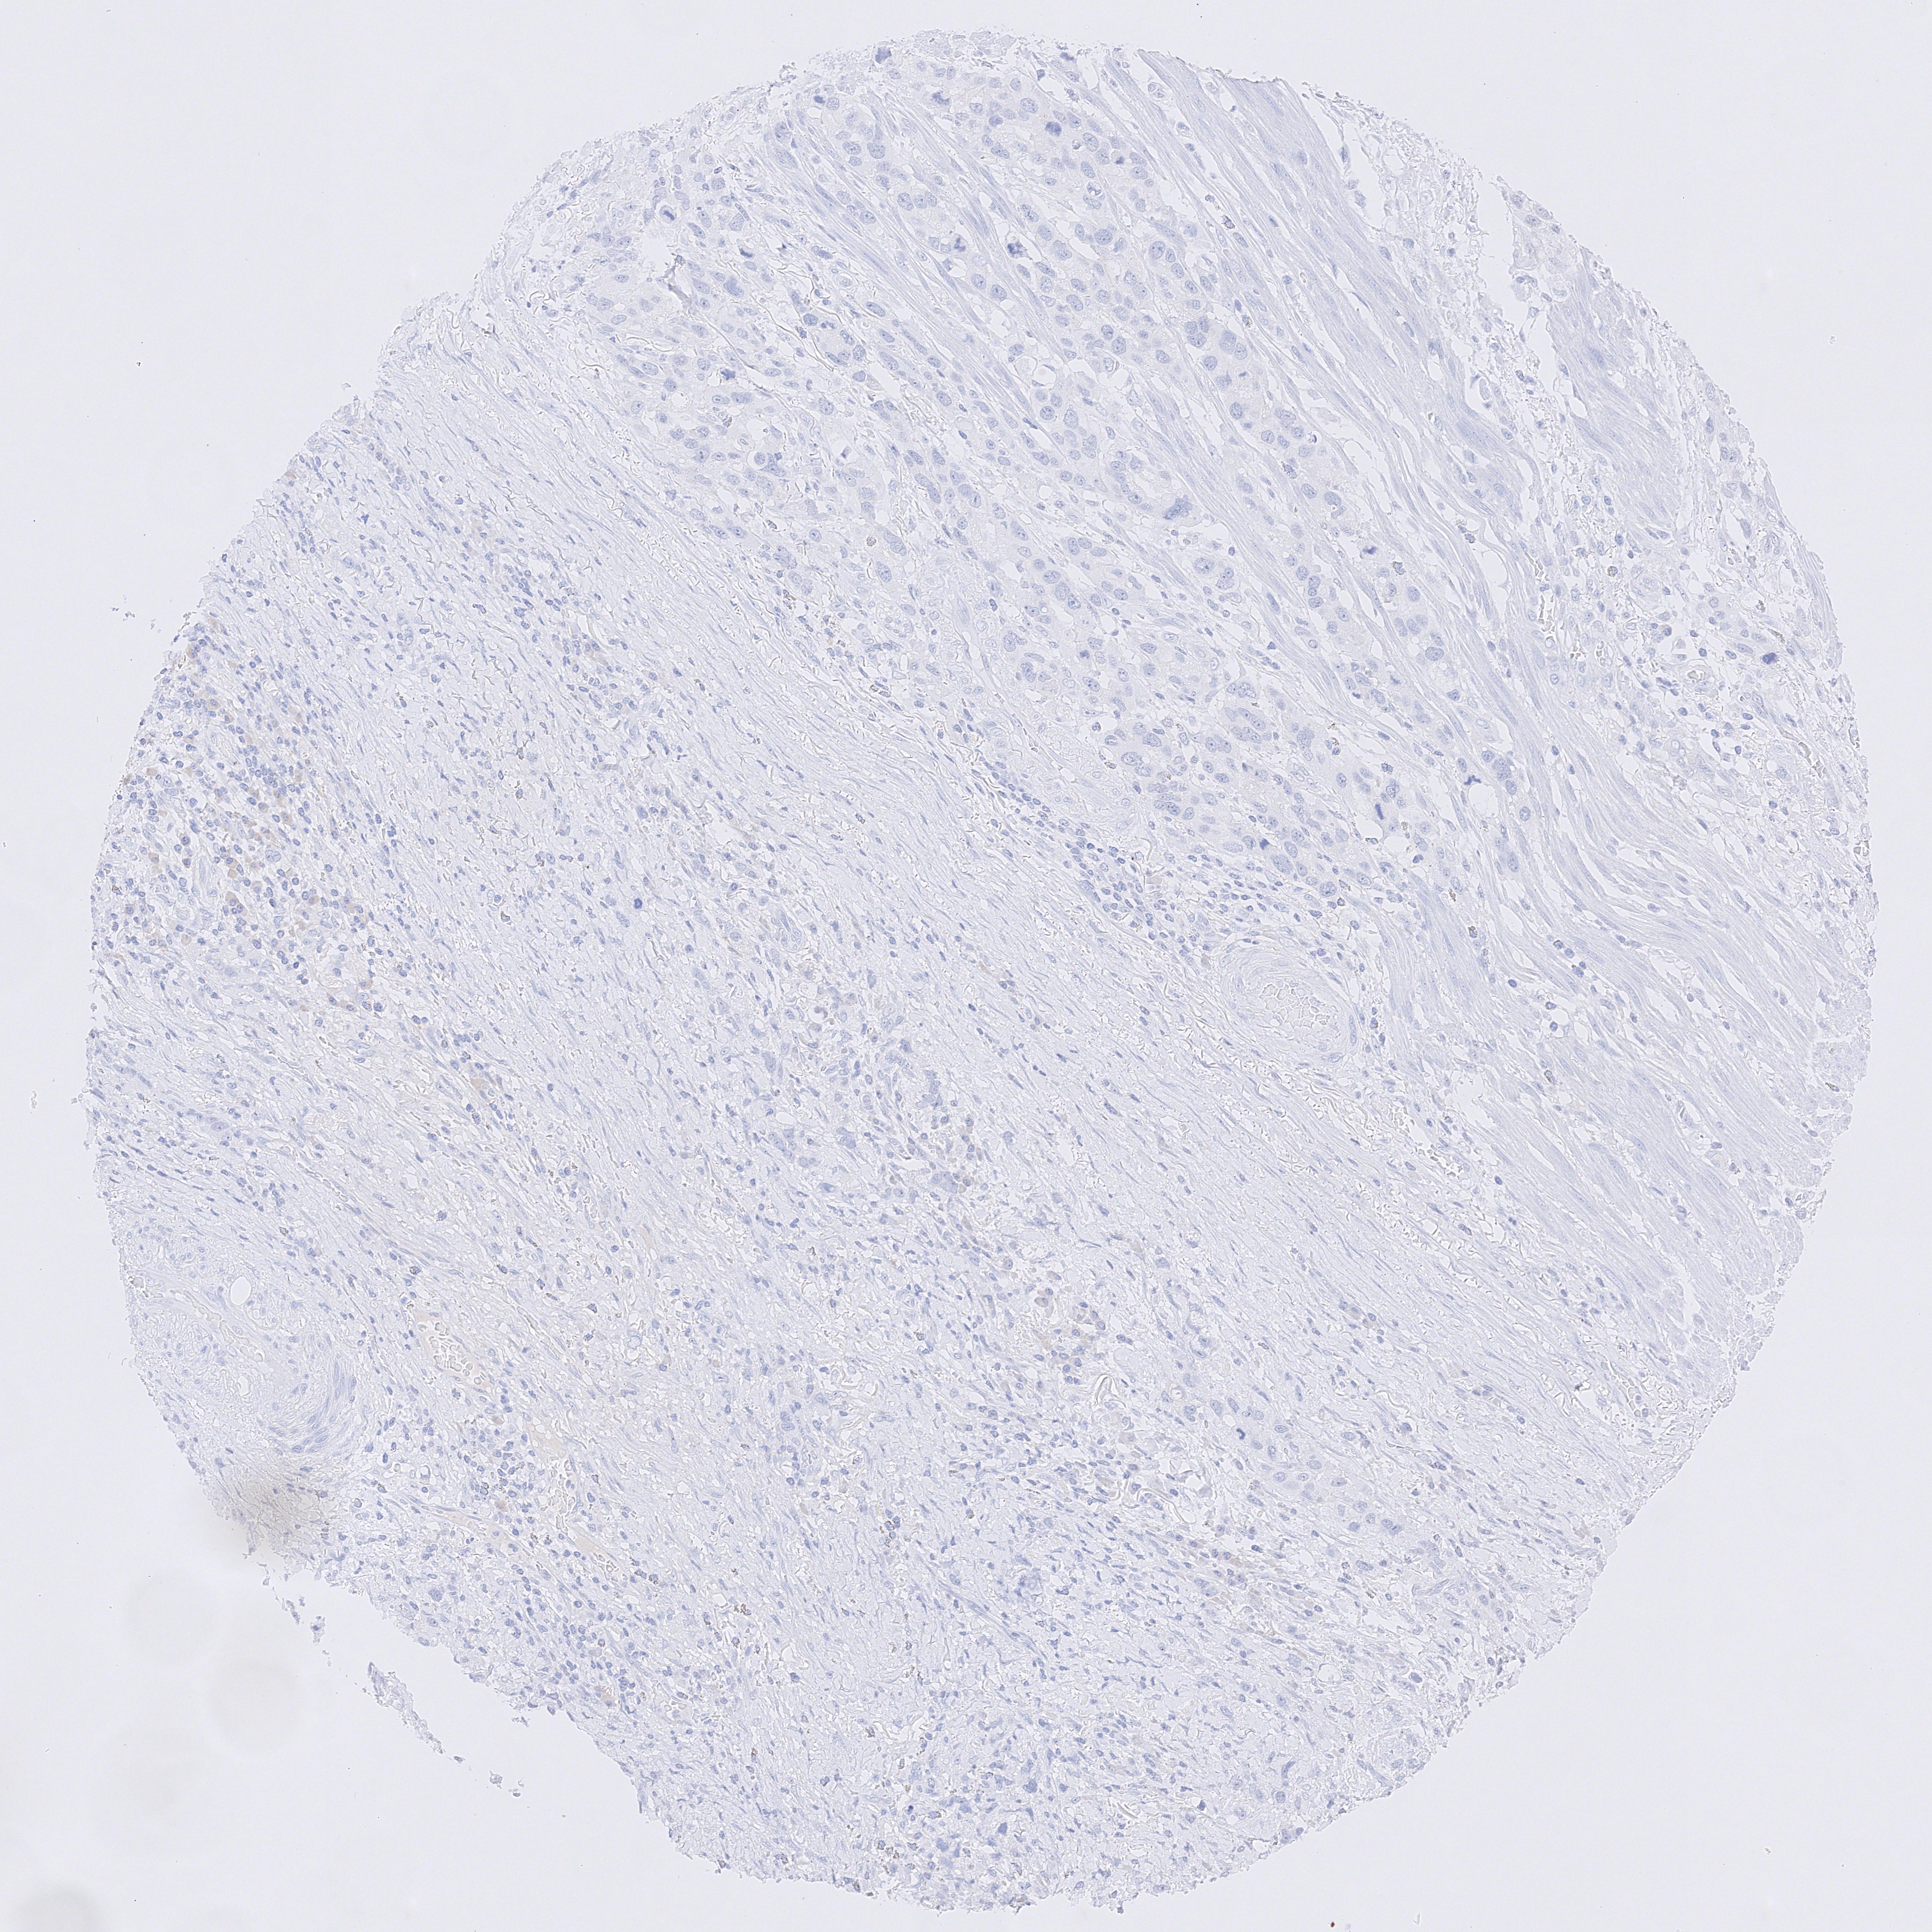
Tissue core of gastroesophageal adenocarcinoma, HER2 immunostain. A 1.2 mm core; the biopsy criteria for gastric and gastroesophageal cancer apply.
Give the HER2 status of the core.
HER2 status: negative.